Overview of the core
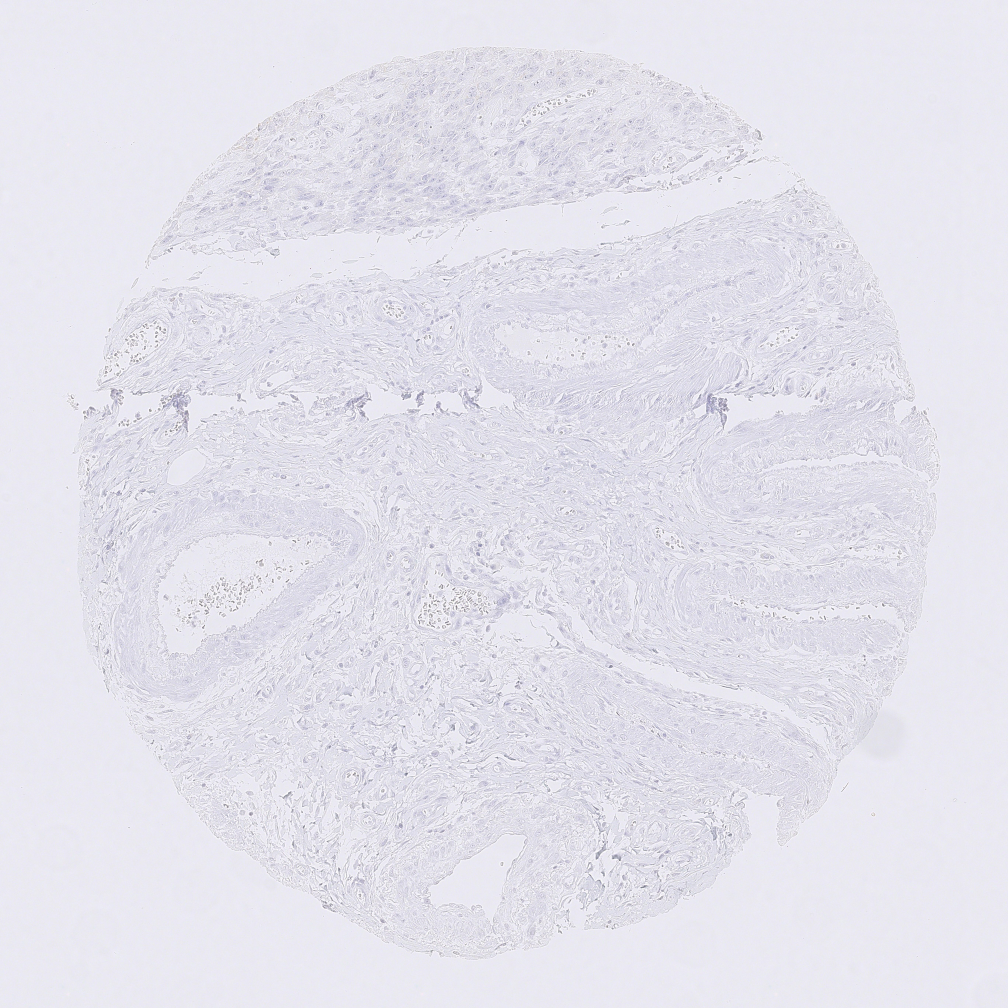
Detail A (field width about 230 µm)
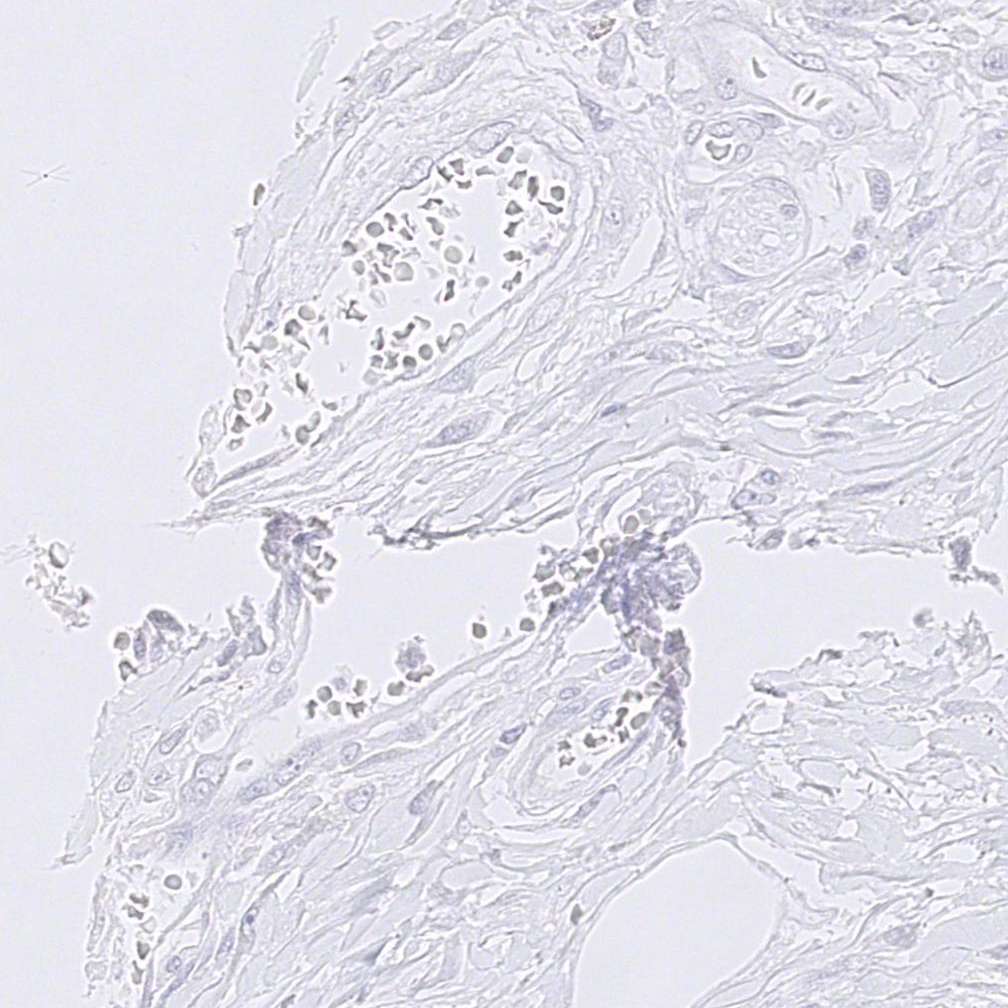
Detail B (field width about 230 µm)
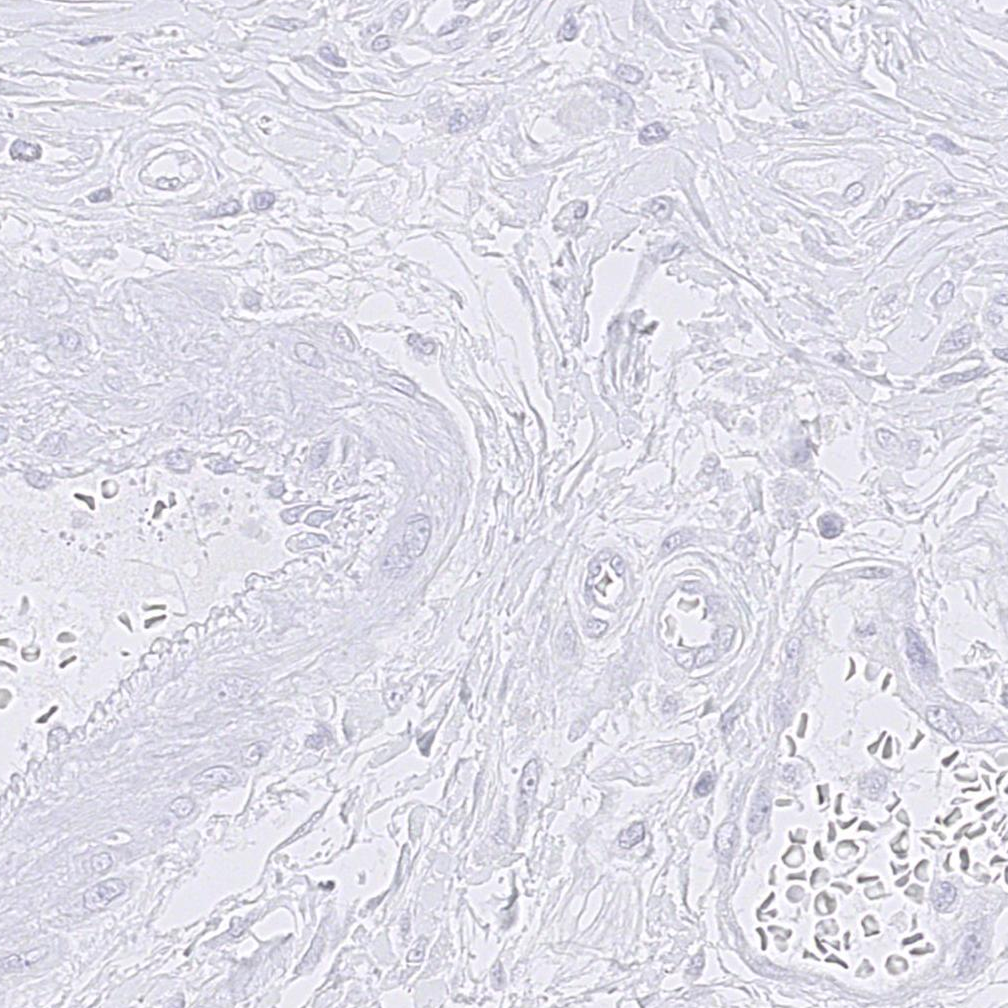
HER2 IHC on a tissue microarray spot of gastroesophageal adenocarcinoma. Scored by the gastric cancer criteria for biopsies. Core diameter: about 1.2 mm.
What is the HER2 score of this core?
HER2 IHC score 0, negative.